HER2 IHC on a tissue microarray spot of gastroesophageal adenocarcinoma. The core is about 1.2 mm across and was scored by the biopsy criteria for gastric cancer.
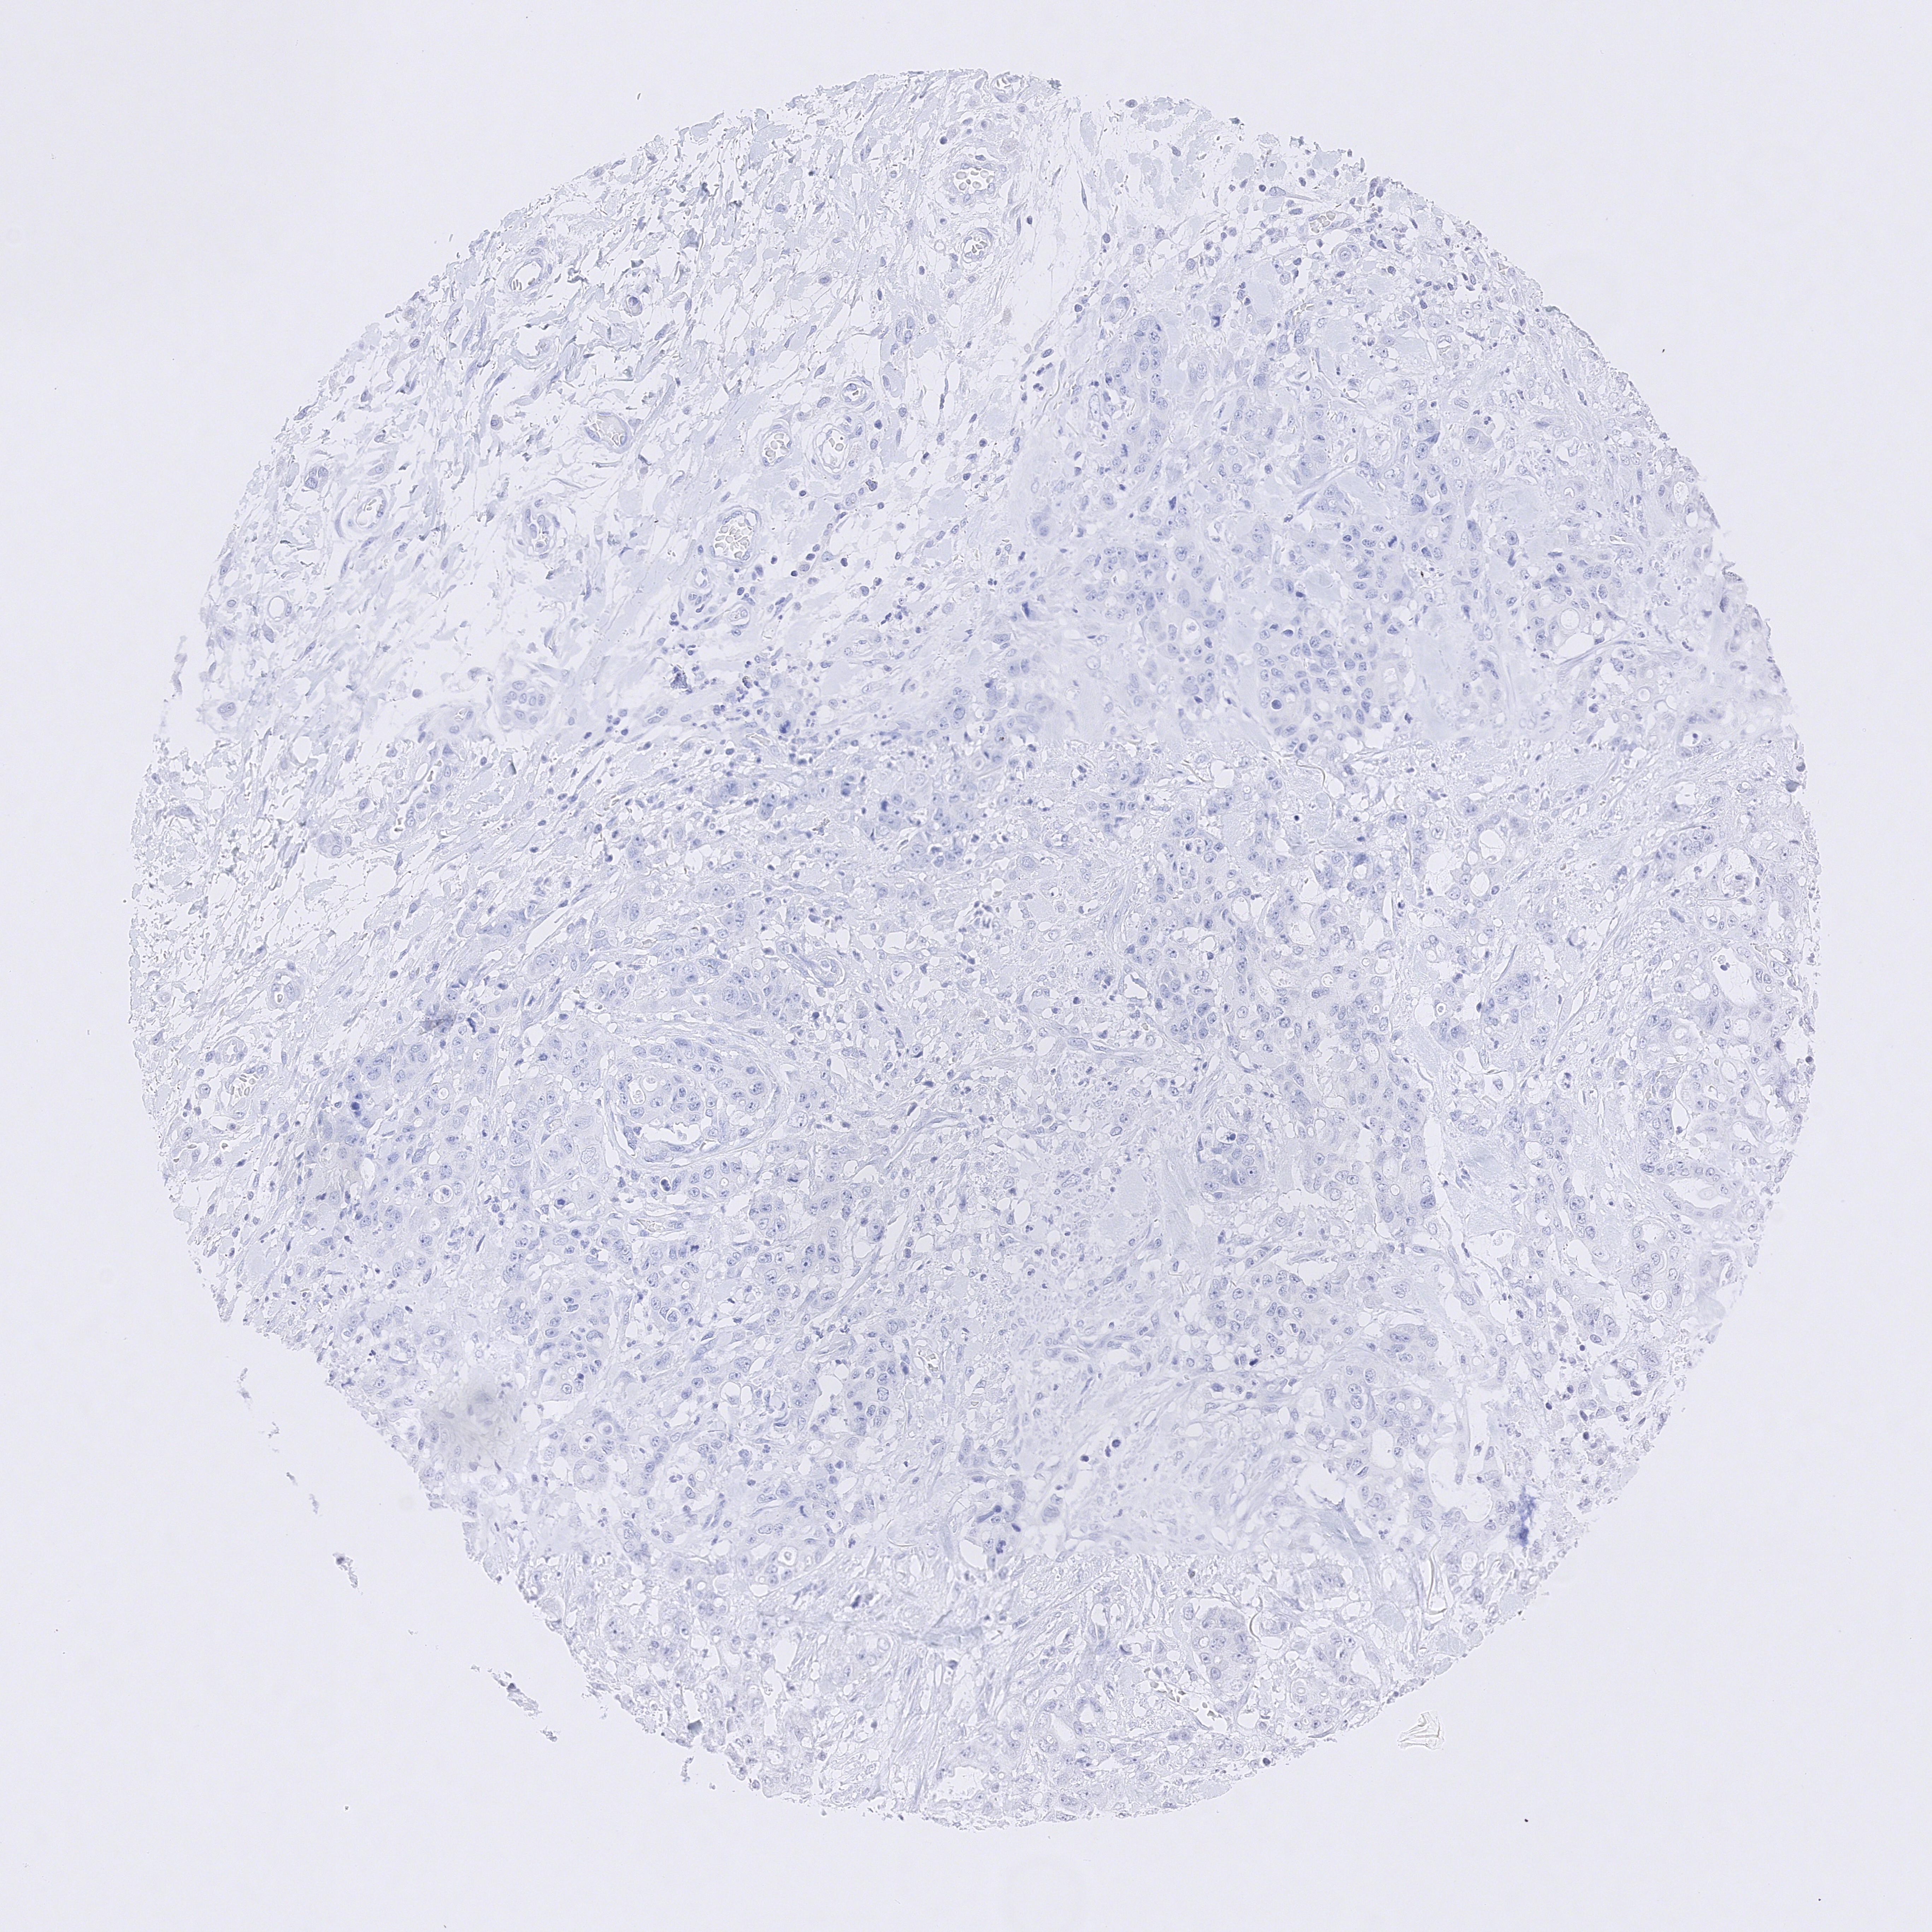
Score 0, which is negative.